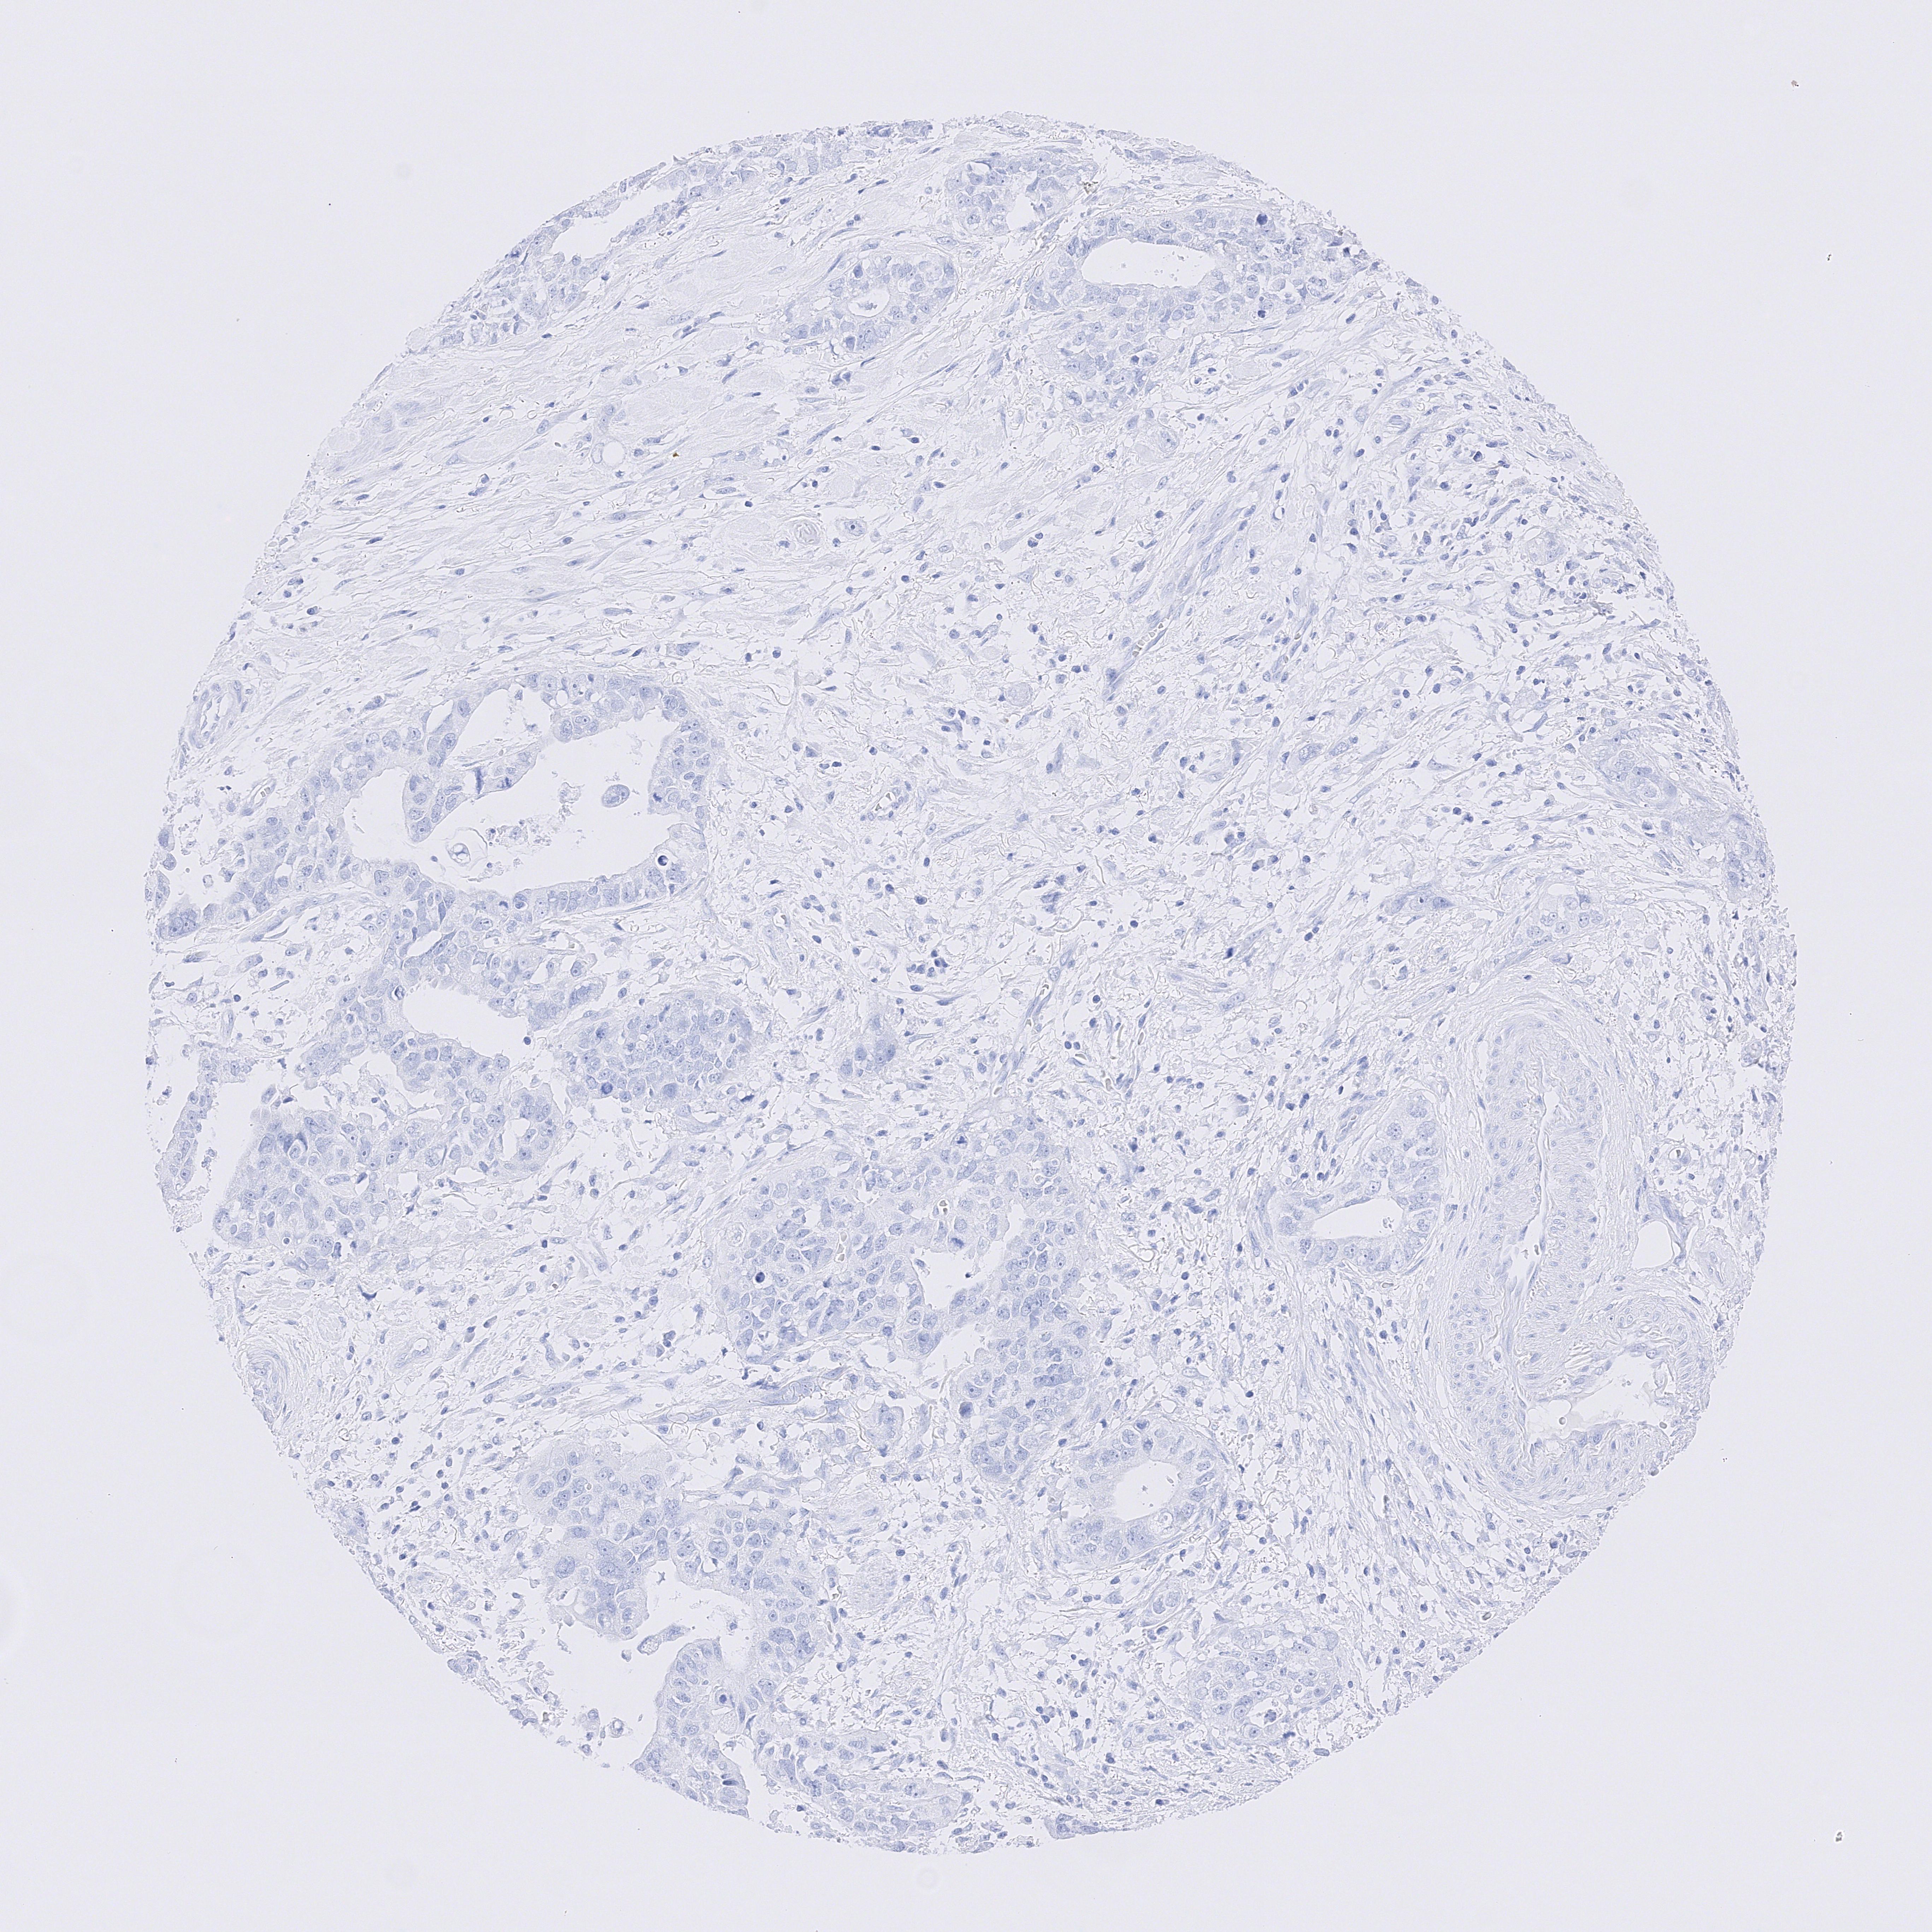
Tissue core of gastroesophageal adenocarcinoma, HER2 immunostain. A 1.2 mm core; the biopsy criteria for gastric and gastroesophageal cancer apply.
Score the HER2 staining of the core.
HER2 IHC score: 0, negative. This score means no membrane staining, or staining in fewer than 5 tumor cells.